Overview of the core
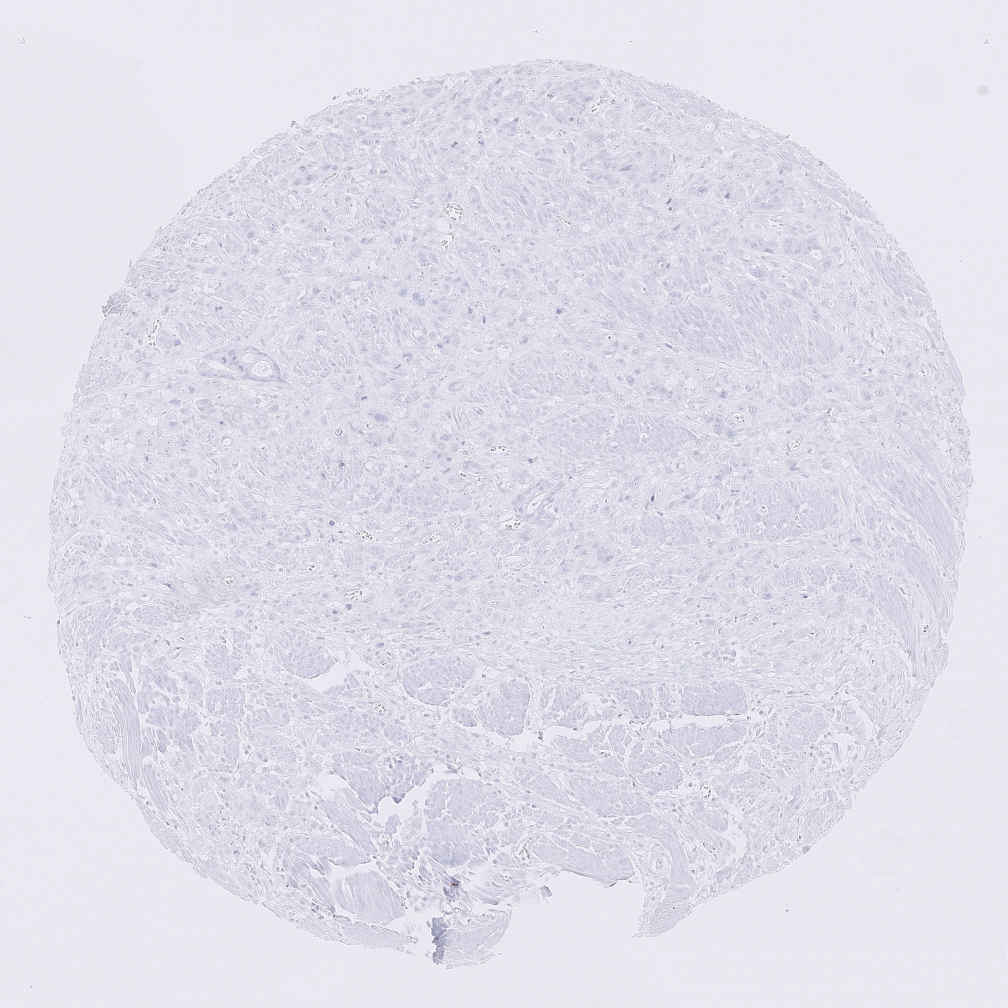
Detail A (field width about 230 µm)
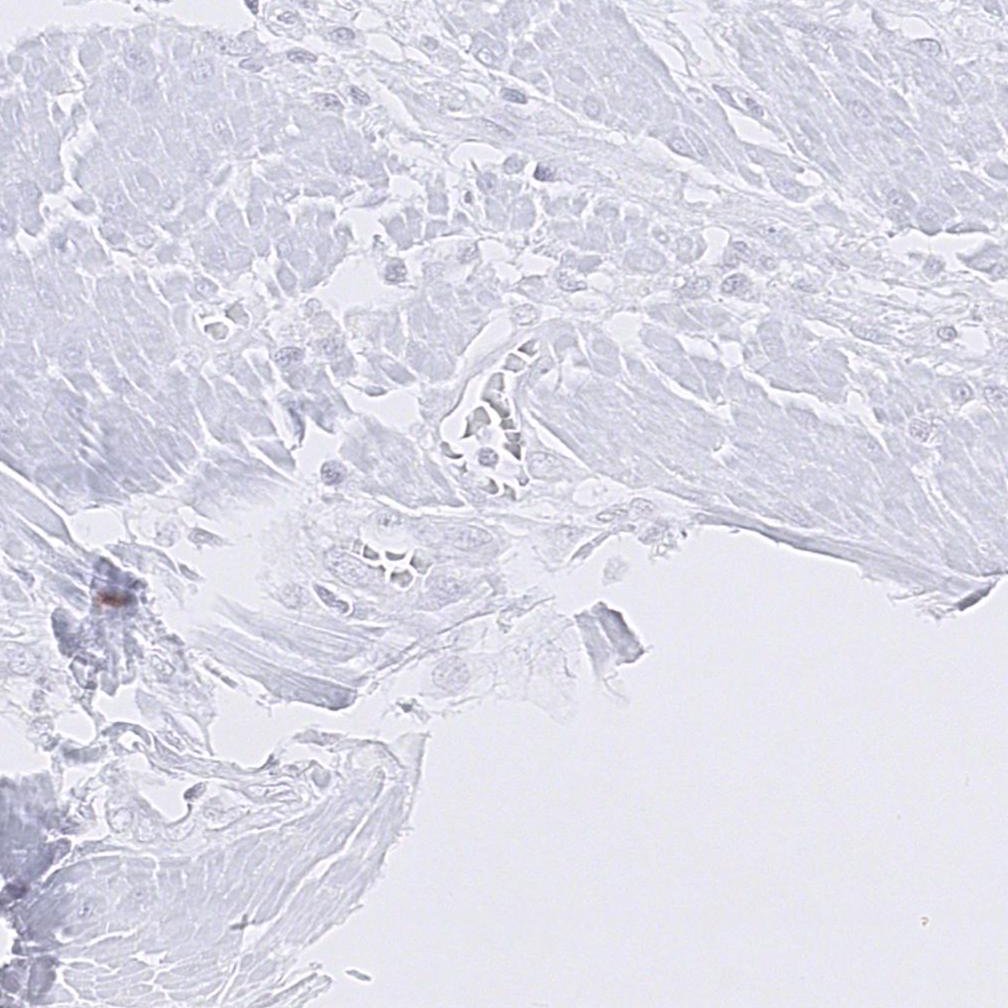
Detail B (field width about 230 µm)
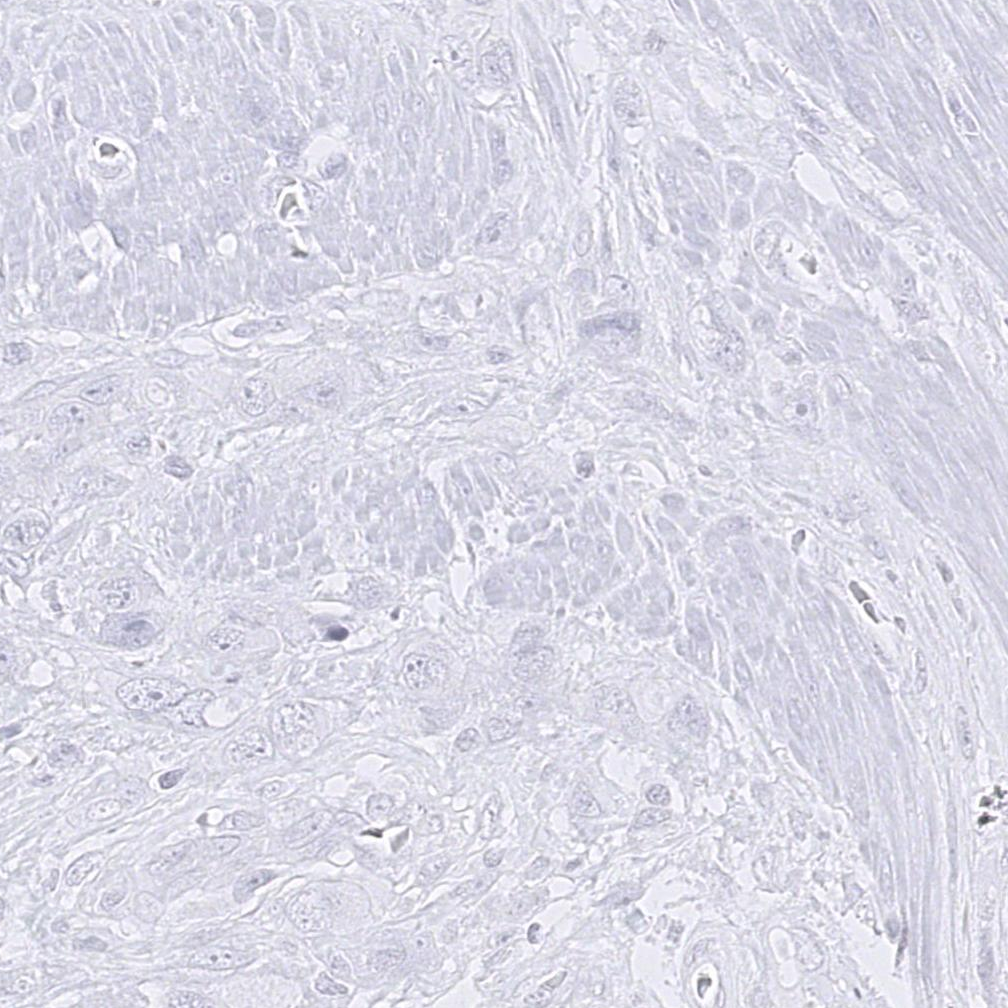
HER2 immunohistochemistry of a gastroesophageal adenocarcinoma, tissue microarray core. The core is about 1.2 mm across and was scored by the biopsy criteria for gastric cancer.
Score 0, which is negative.